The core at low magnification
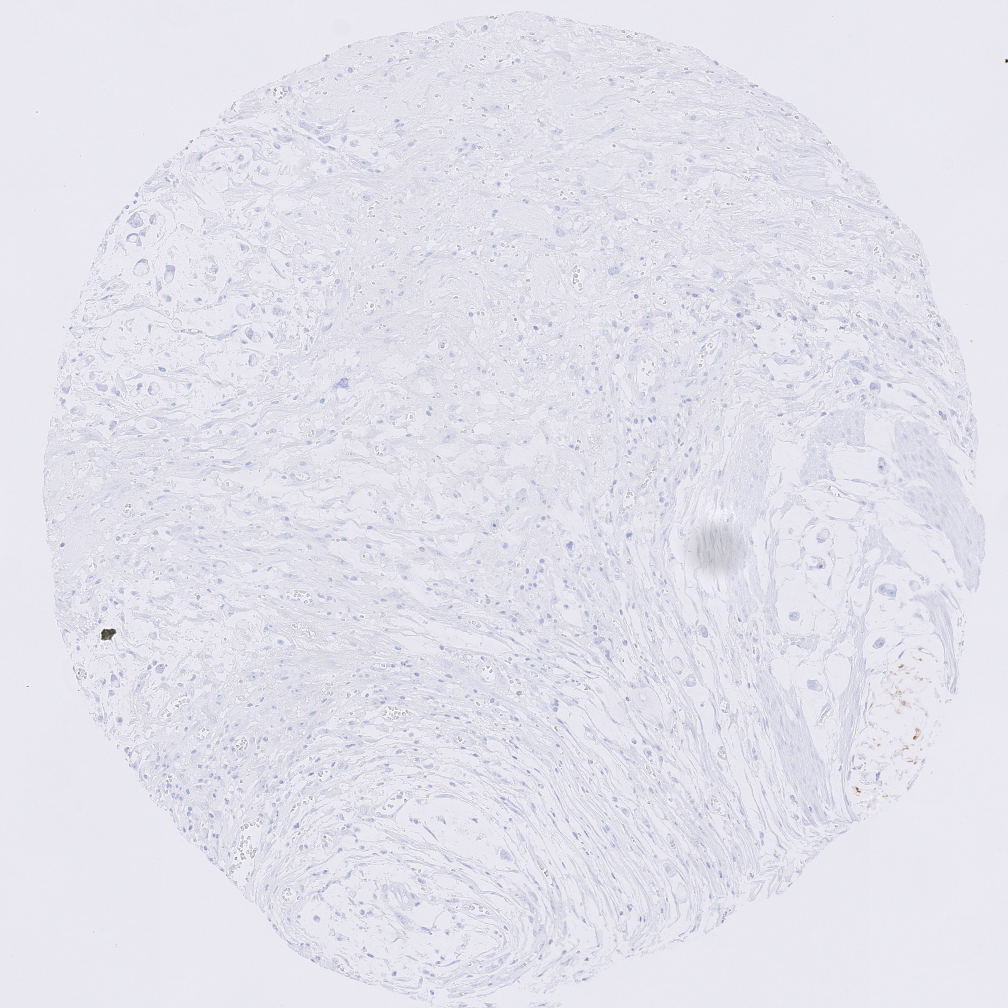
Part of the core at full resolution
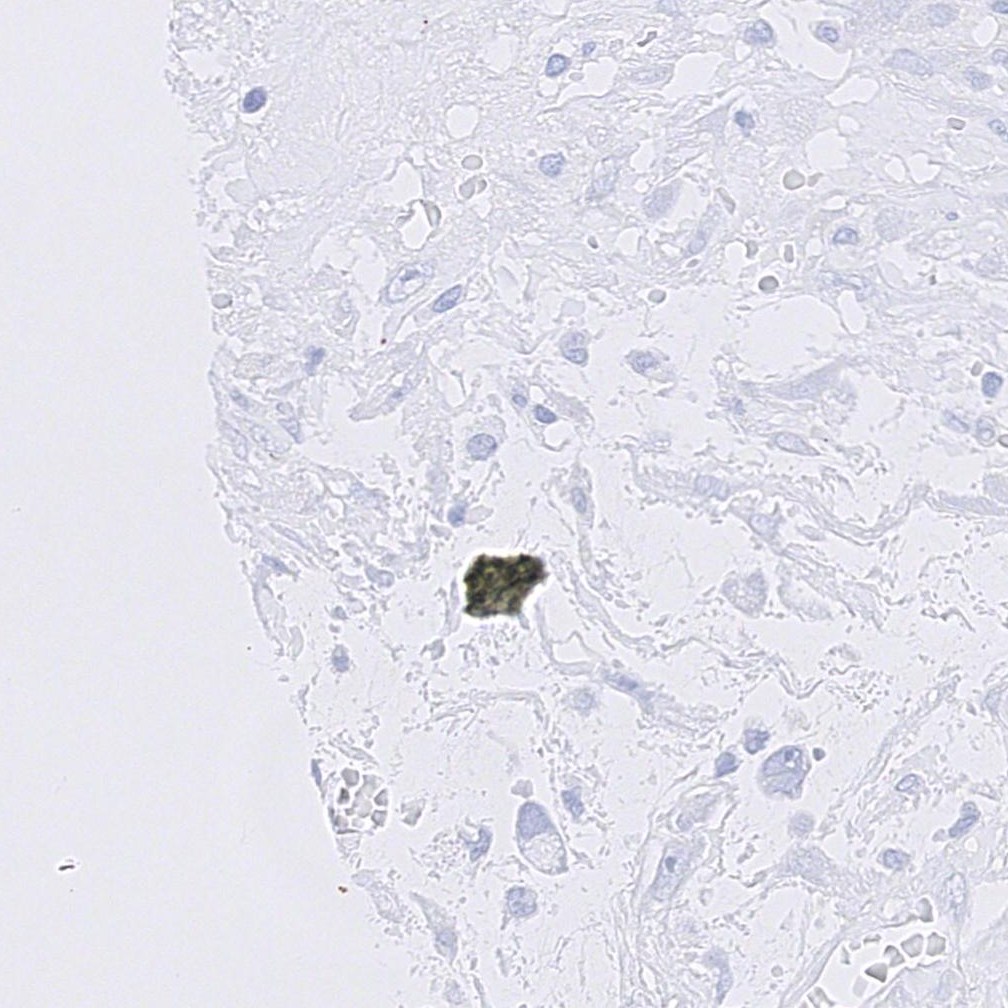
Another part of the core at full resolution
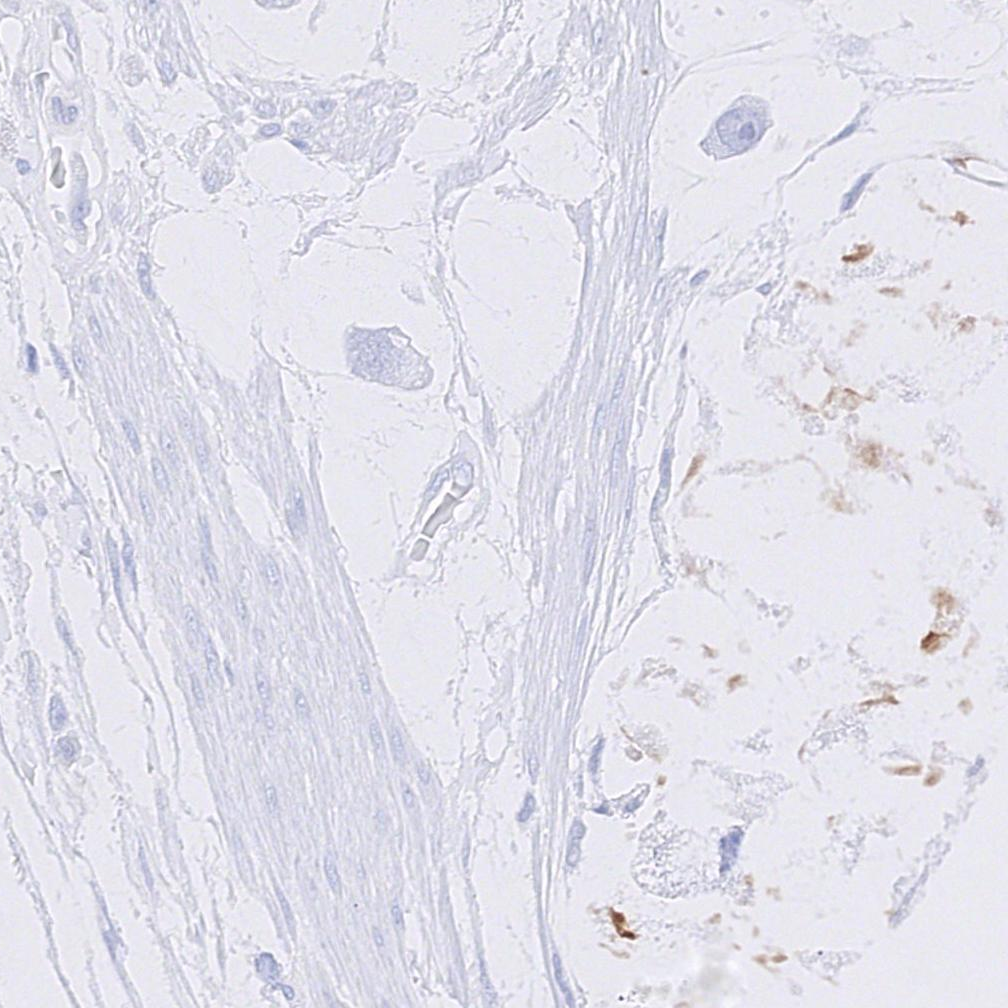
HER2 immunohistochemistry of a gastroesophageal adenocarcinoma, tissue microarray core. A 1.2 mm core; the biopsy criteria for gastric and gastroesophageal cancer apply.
IHC score: 0, negative. This score means no membrane staining, or staining in fewer than 5 tumor cells.